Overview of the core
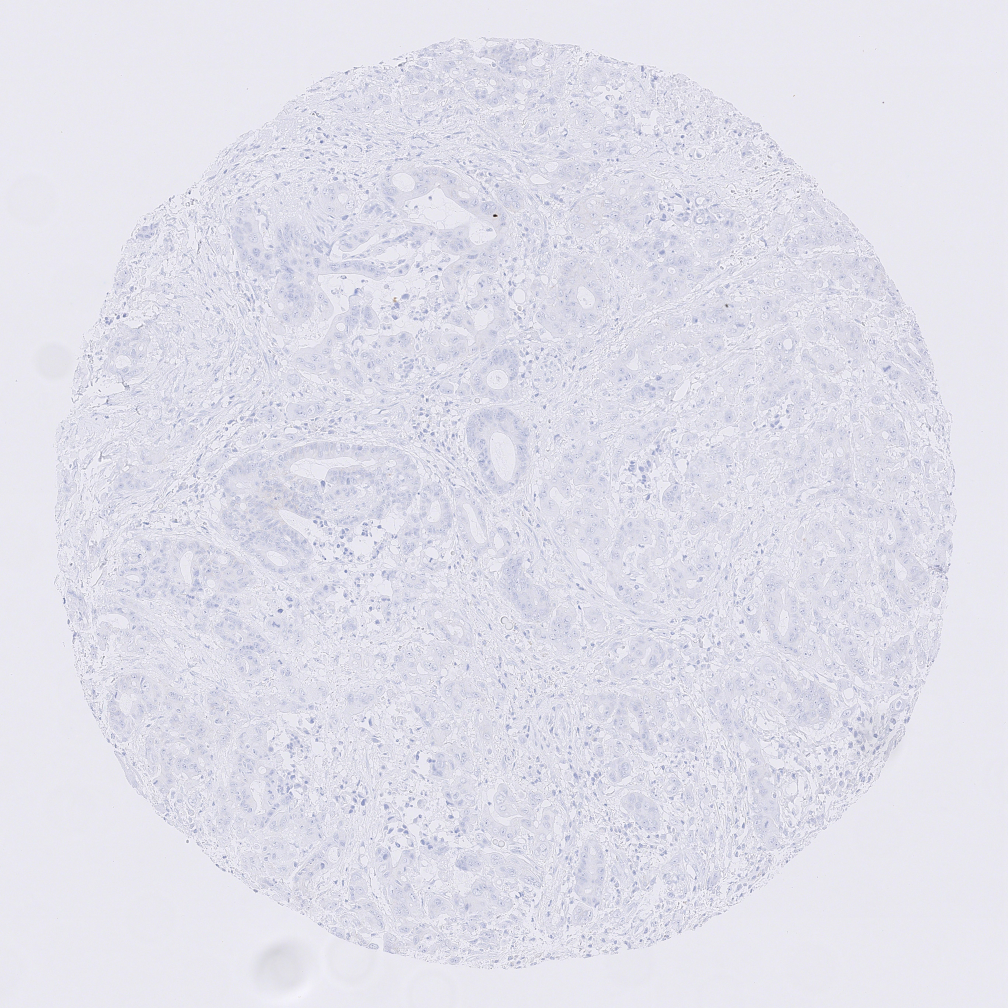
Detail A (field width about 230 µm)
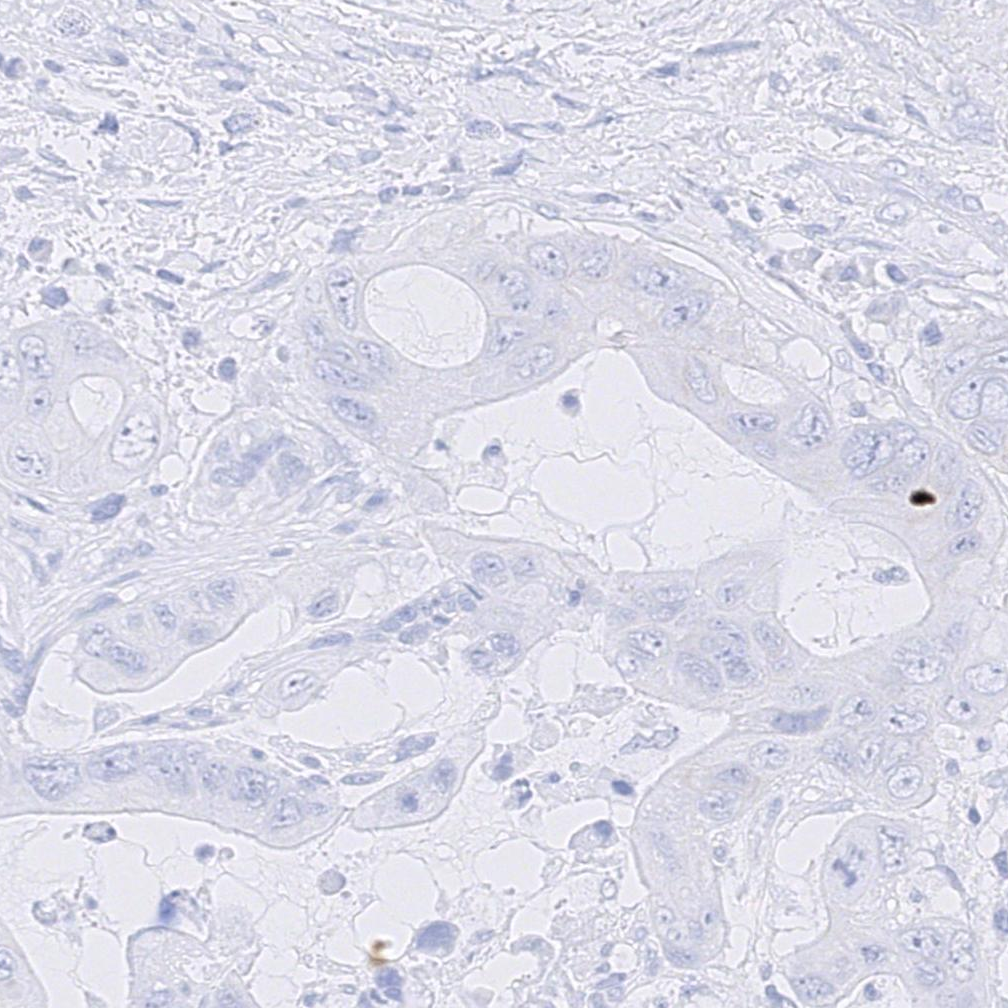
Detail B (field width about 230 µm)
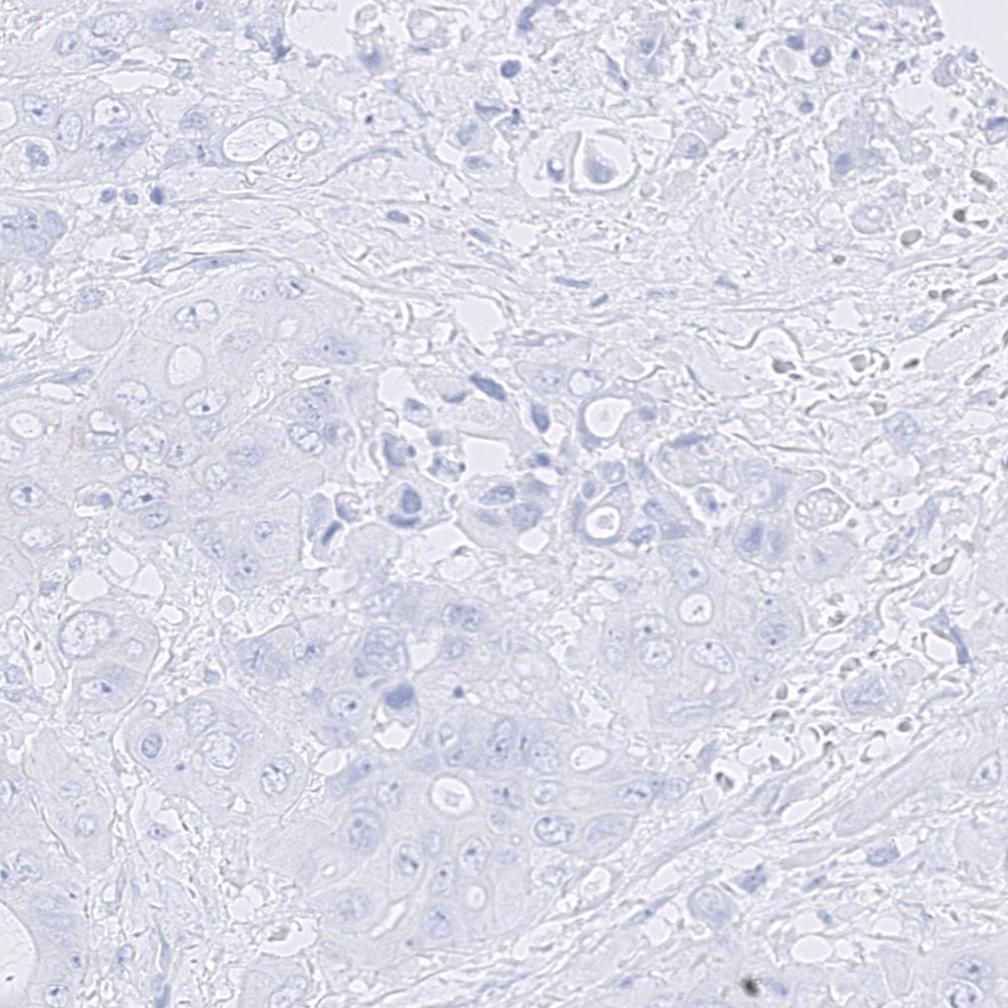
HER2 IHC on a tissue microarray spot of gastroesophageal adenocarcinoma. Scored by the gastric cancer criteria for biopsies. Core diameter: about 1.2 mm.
Score 0, which is negative.